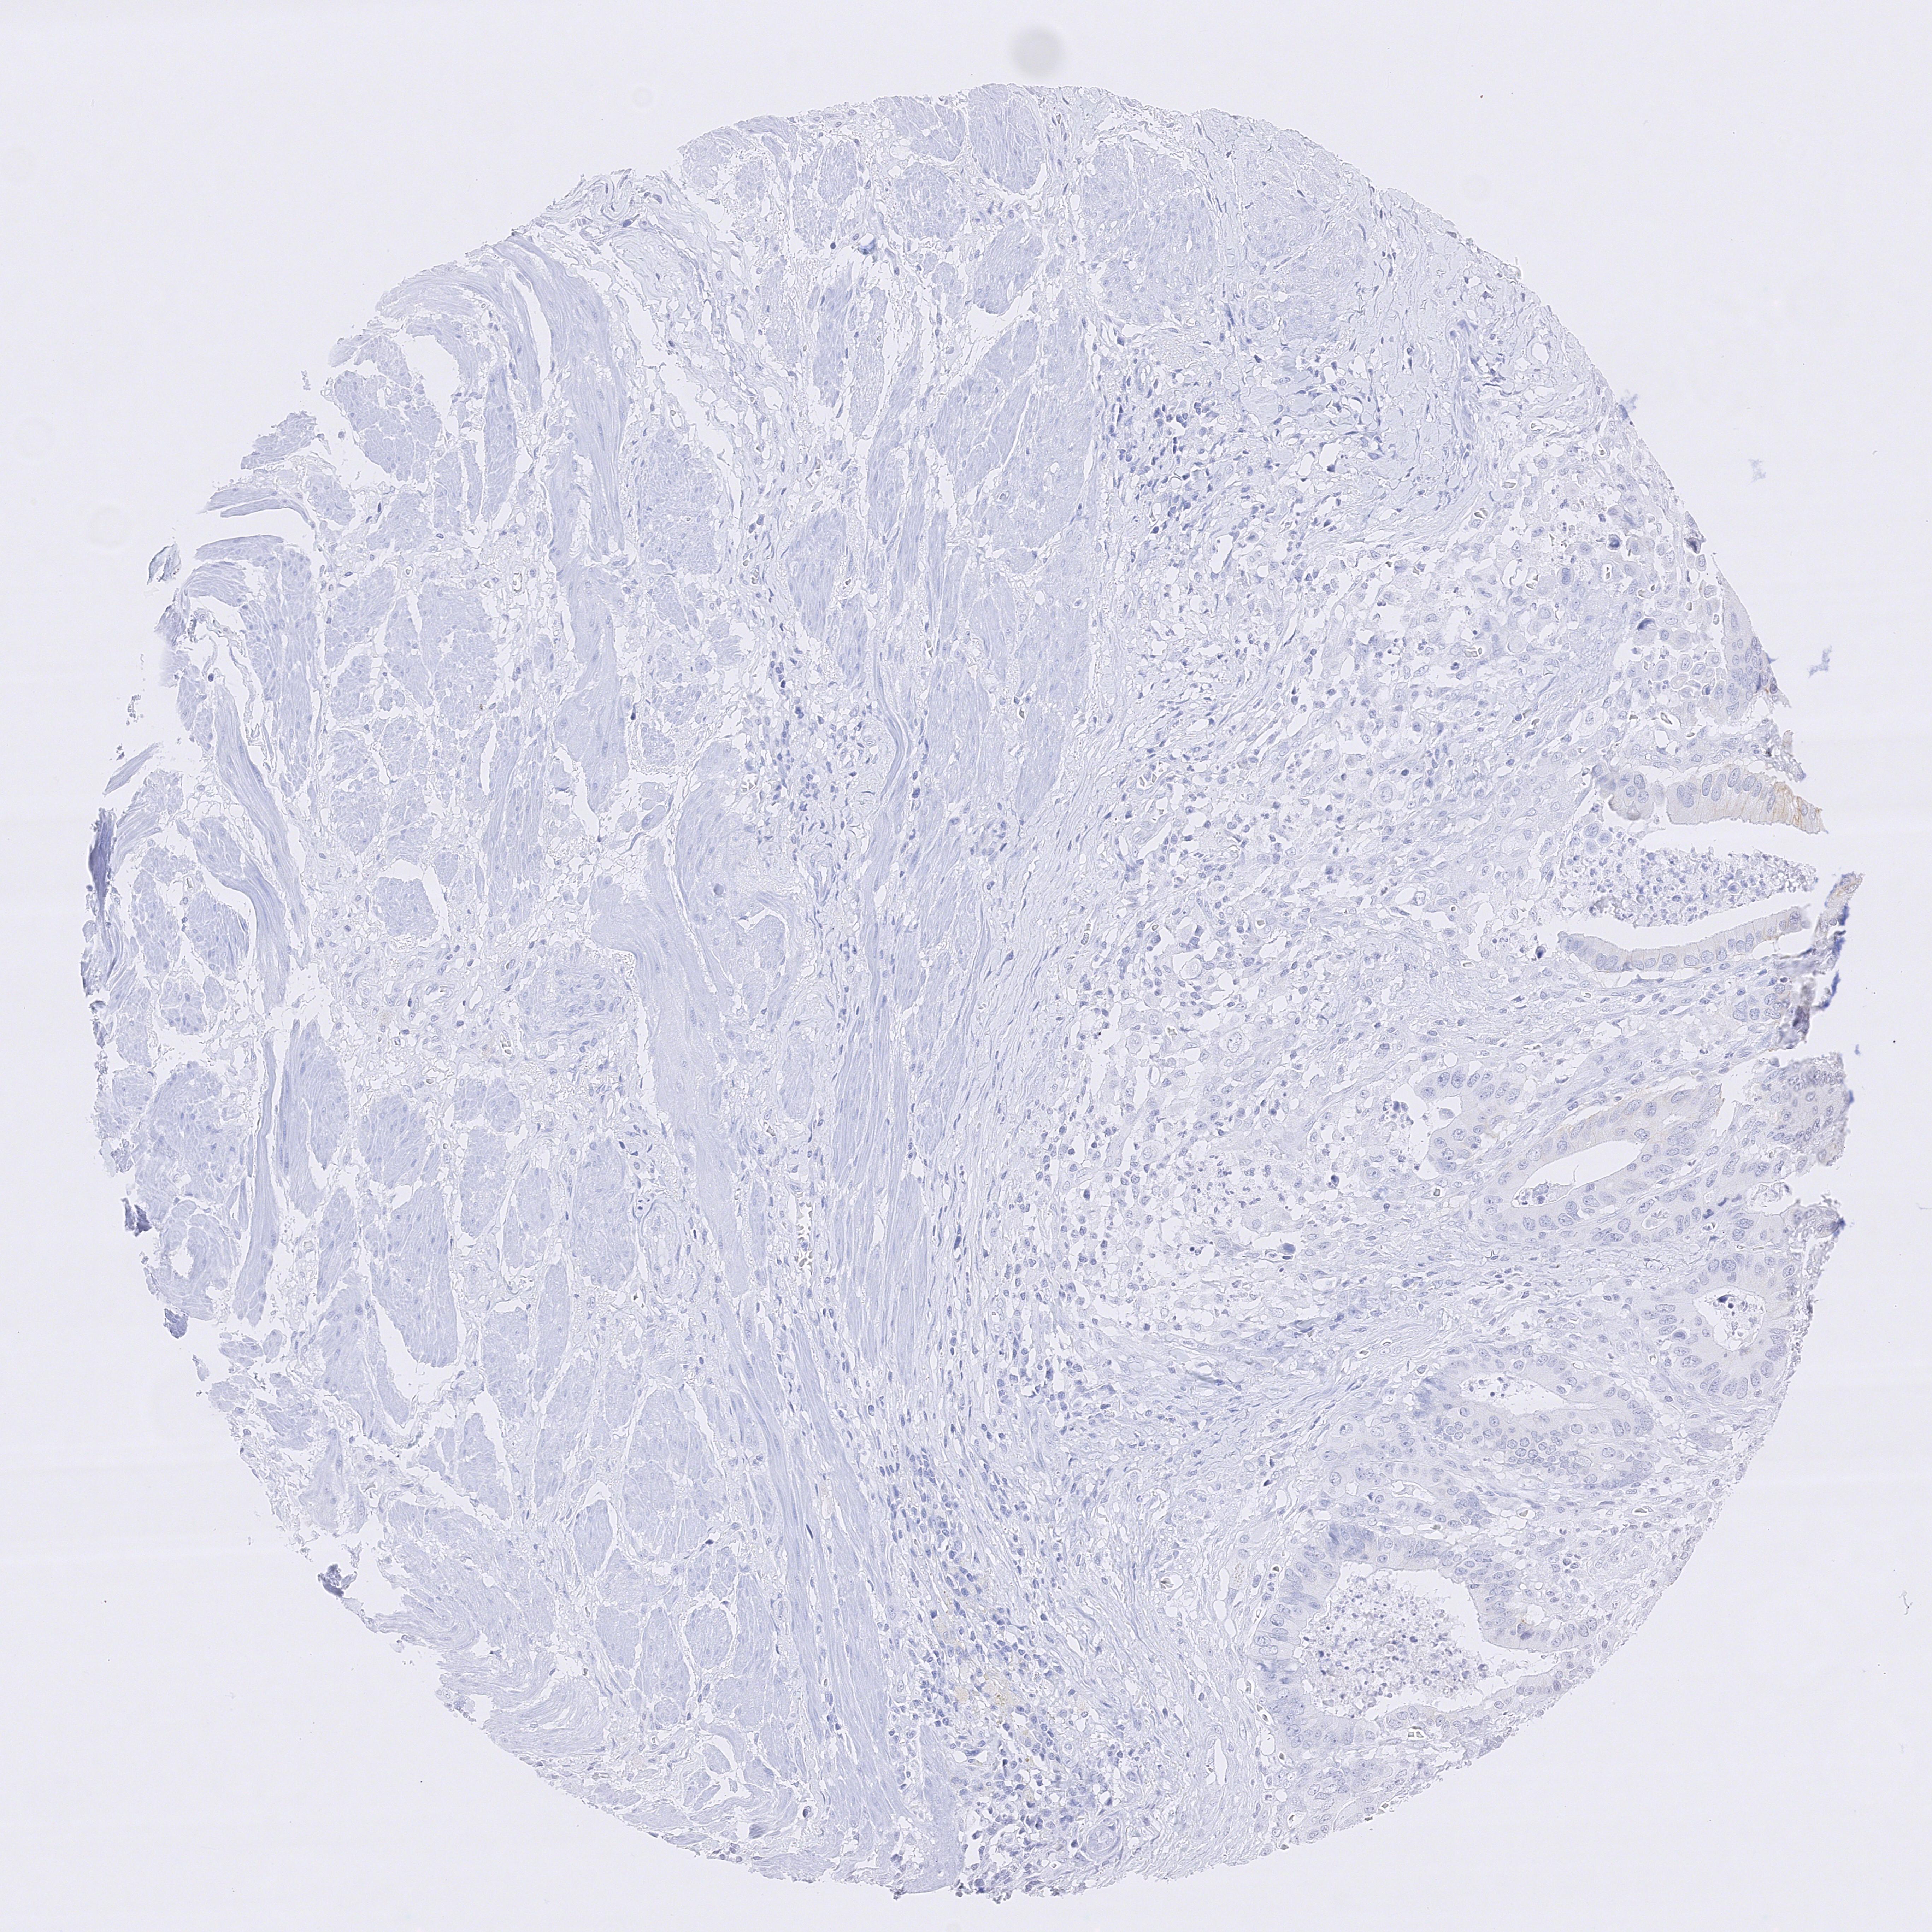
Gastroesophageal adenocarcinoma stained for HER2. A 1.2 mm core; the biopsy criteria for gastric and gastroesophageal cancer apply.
IHC score 0, defined as no group of 5 or more tumor cells with membrane staining. The result is negative.